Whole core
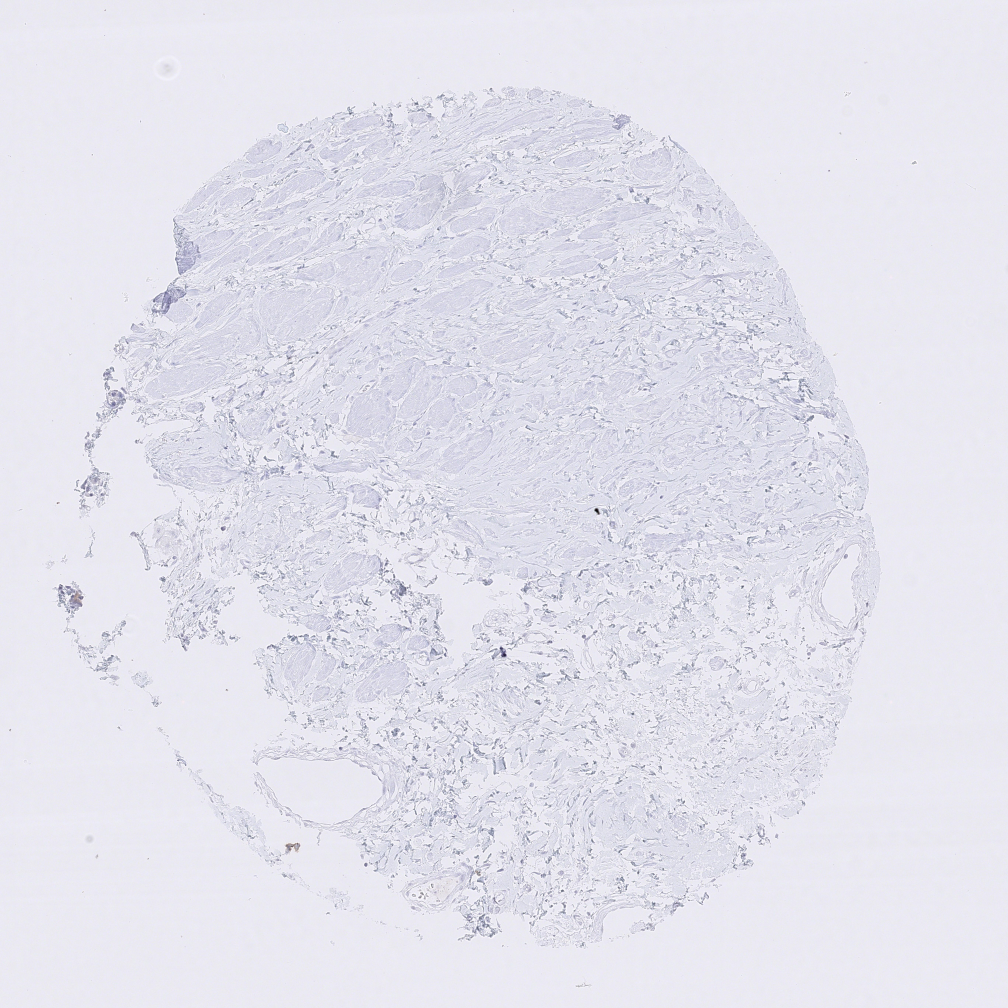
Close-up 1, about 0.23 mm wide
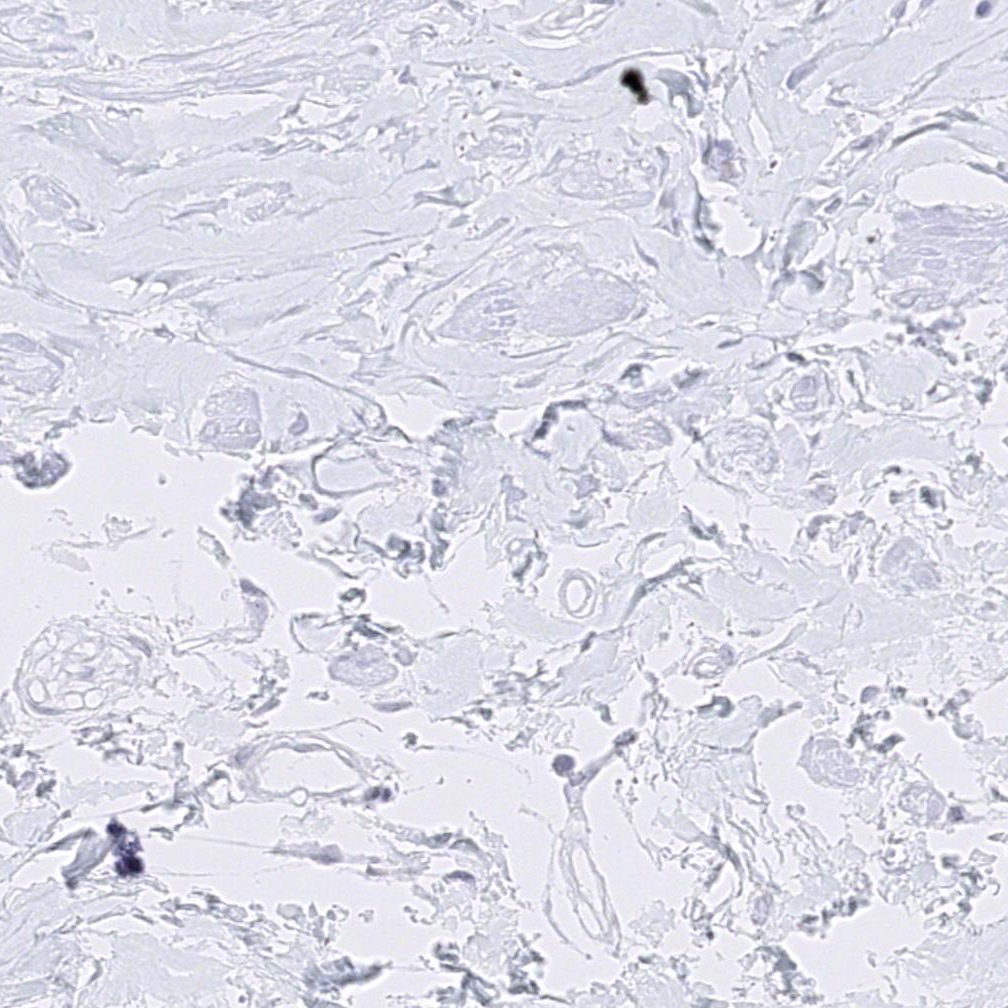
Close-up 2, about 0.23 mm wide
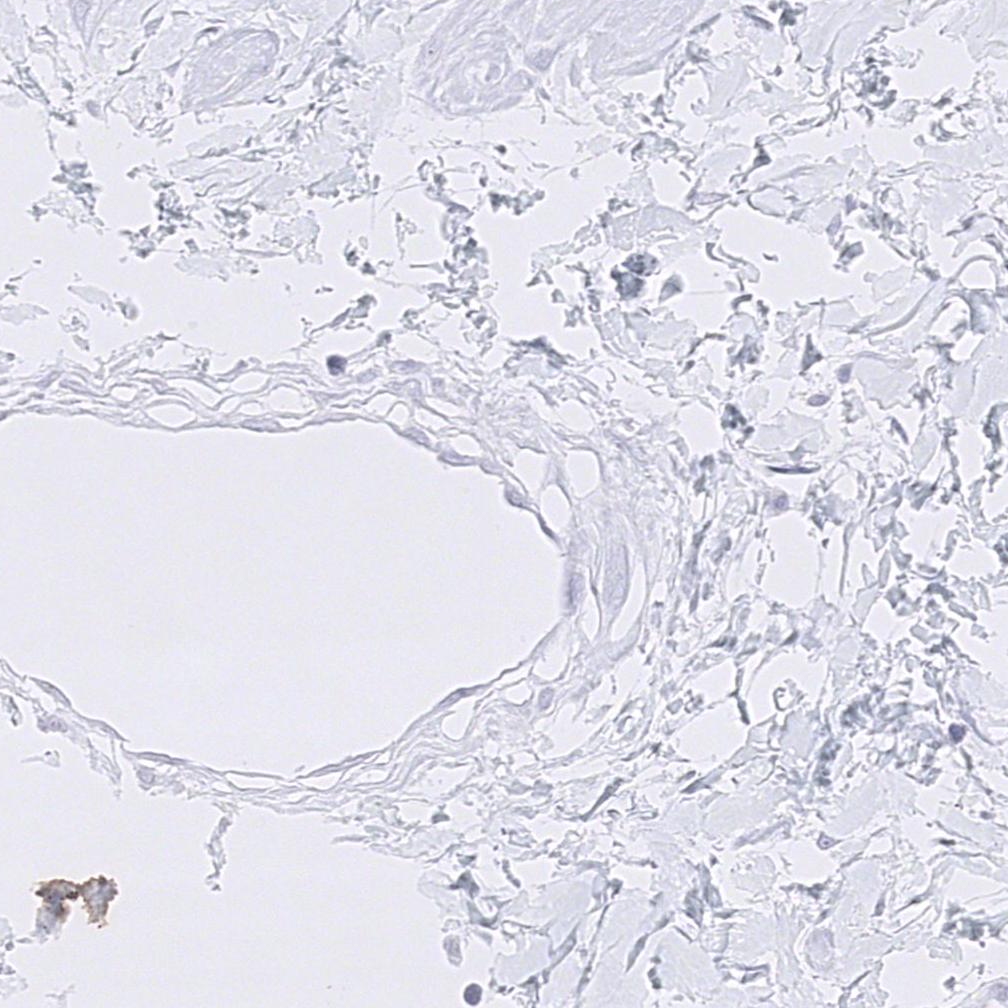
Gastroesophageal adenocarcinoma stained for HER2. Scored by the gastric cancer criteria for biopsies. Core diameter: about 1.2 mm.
HER2 score 0, defined as no group of 5 or more tumor cells with membrane staining. The result is negative.